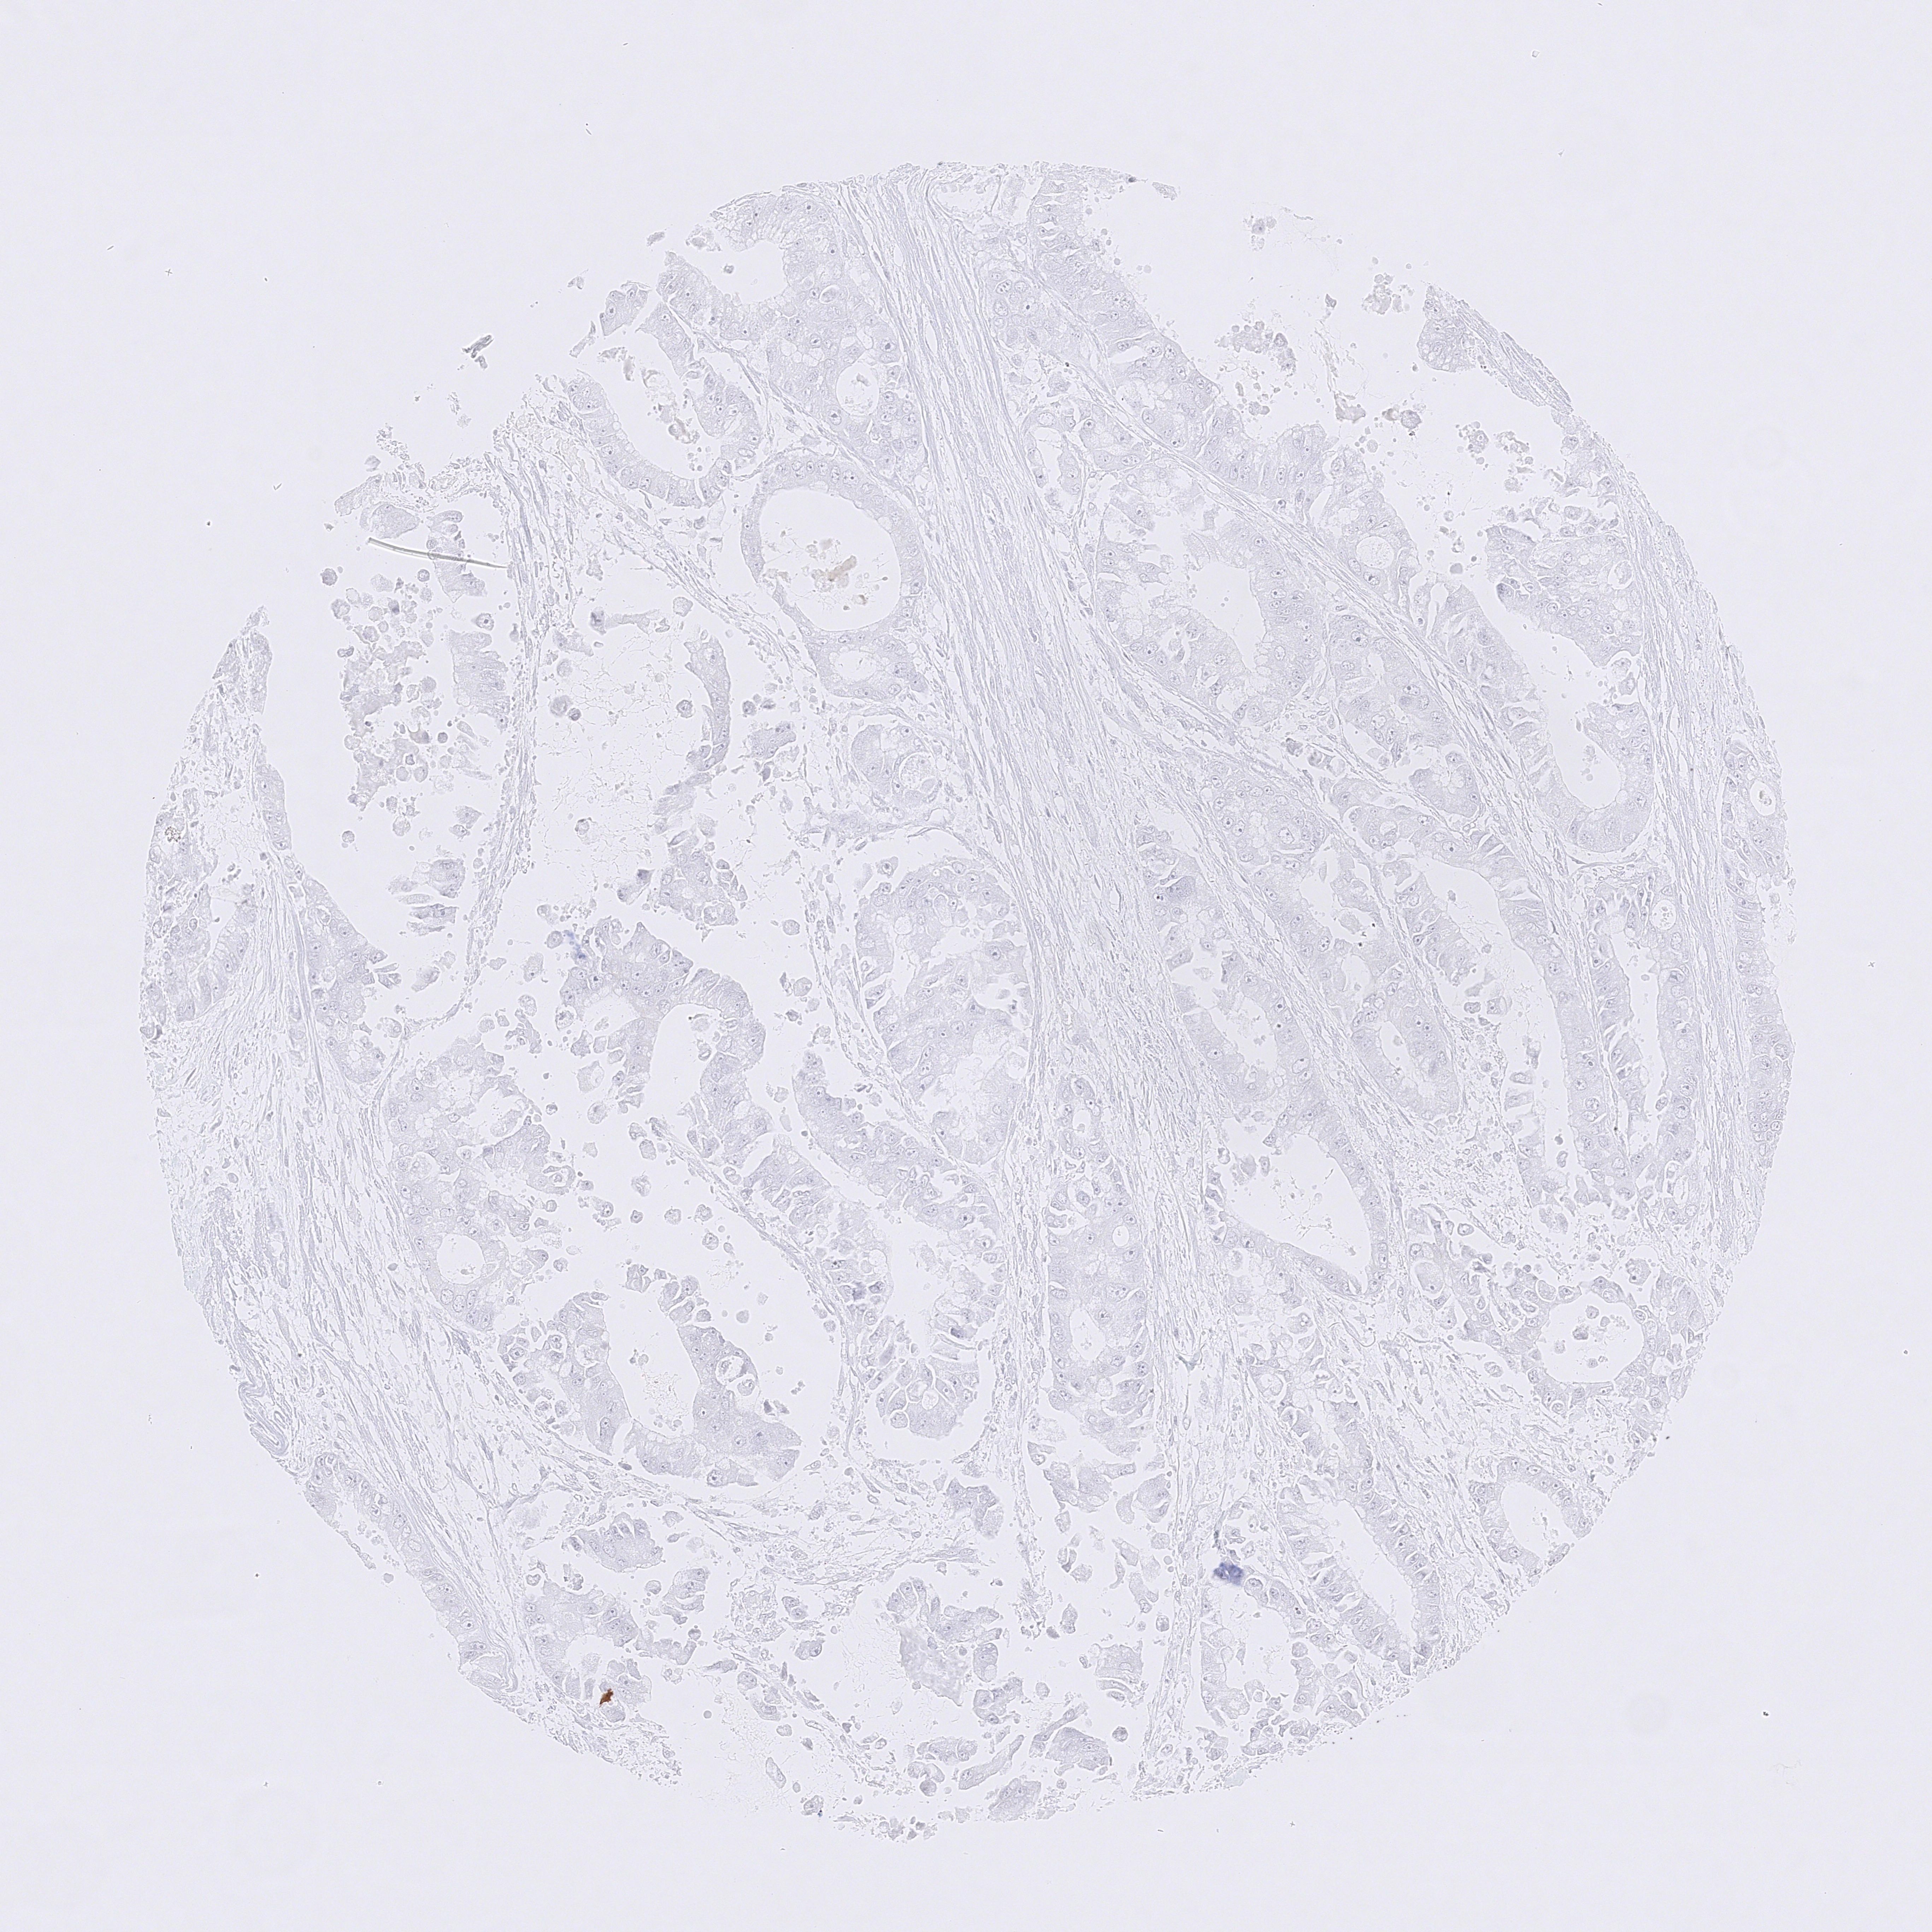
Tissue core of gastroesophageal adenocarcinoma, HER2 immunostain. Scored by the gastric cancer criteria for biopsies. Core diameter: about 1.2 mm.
{"her2_score": "0", "interpretation": "negative"}